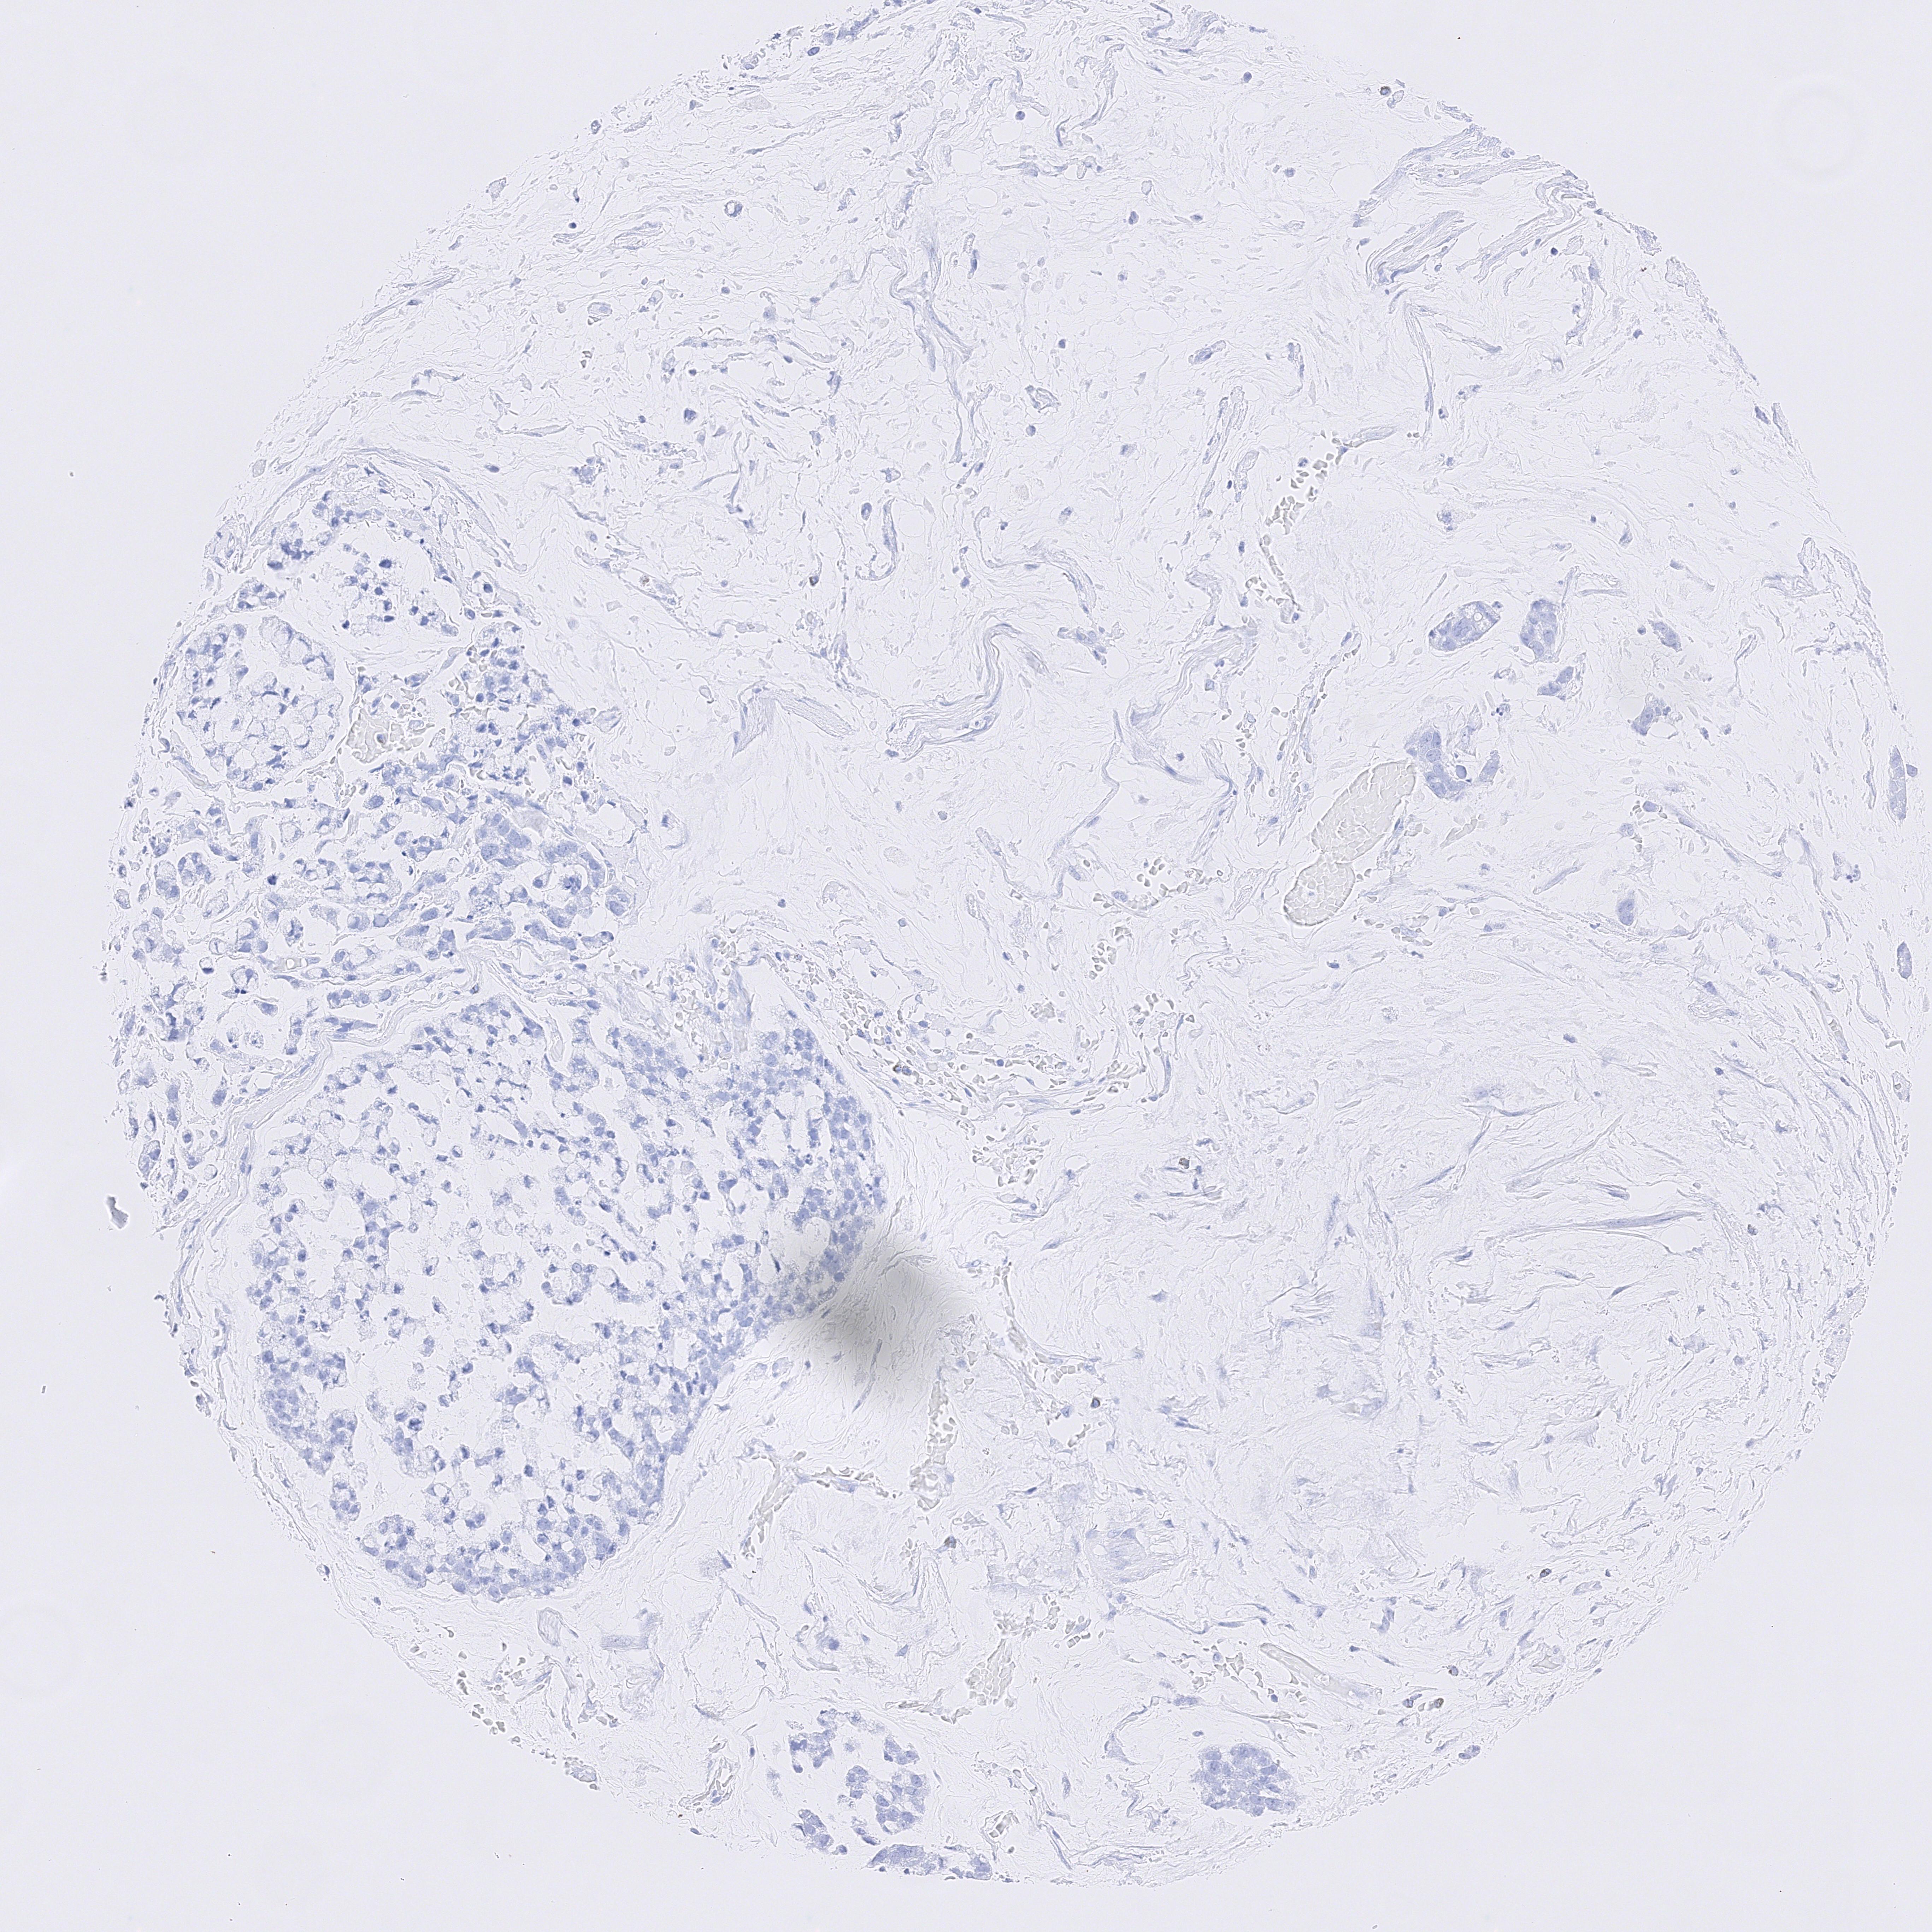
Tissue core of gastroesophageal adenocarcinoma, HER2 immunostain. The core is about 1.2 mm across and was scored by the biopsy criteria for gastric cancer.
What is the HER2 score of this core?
Score 0, which is negative.